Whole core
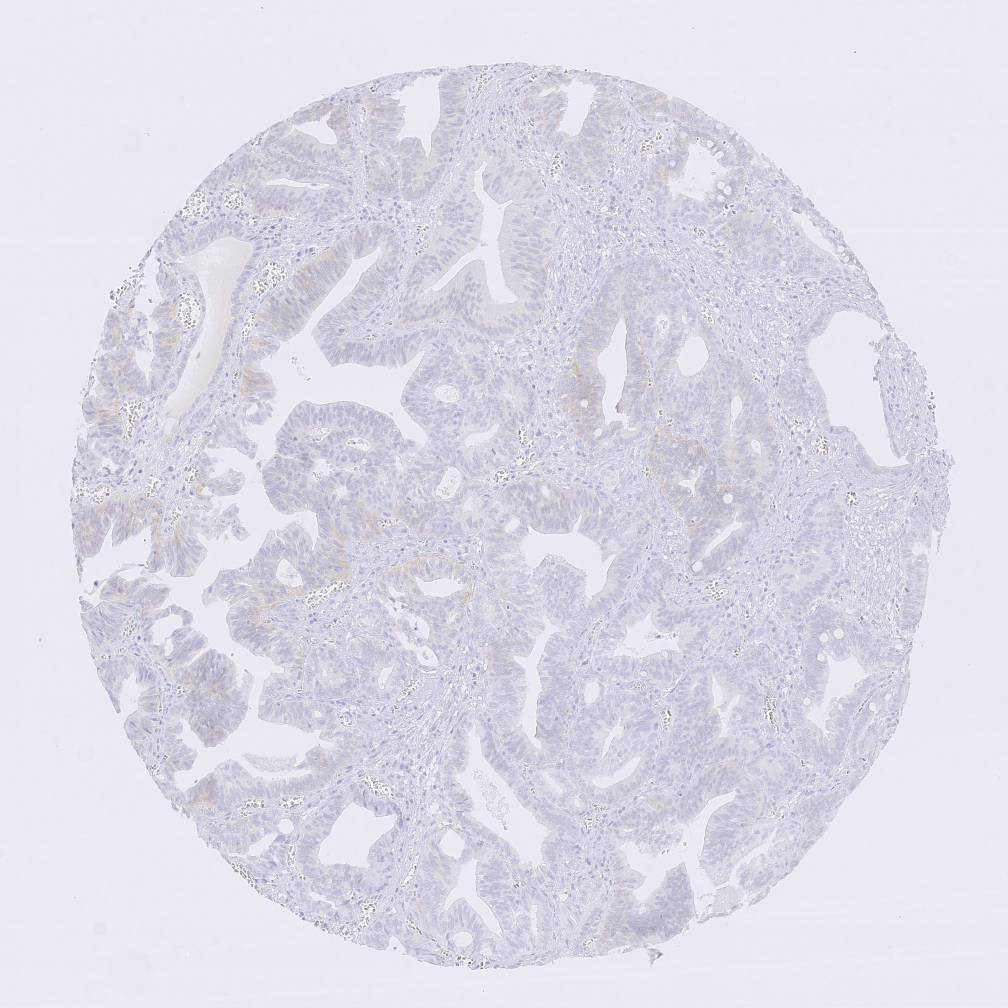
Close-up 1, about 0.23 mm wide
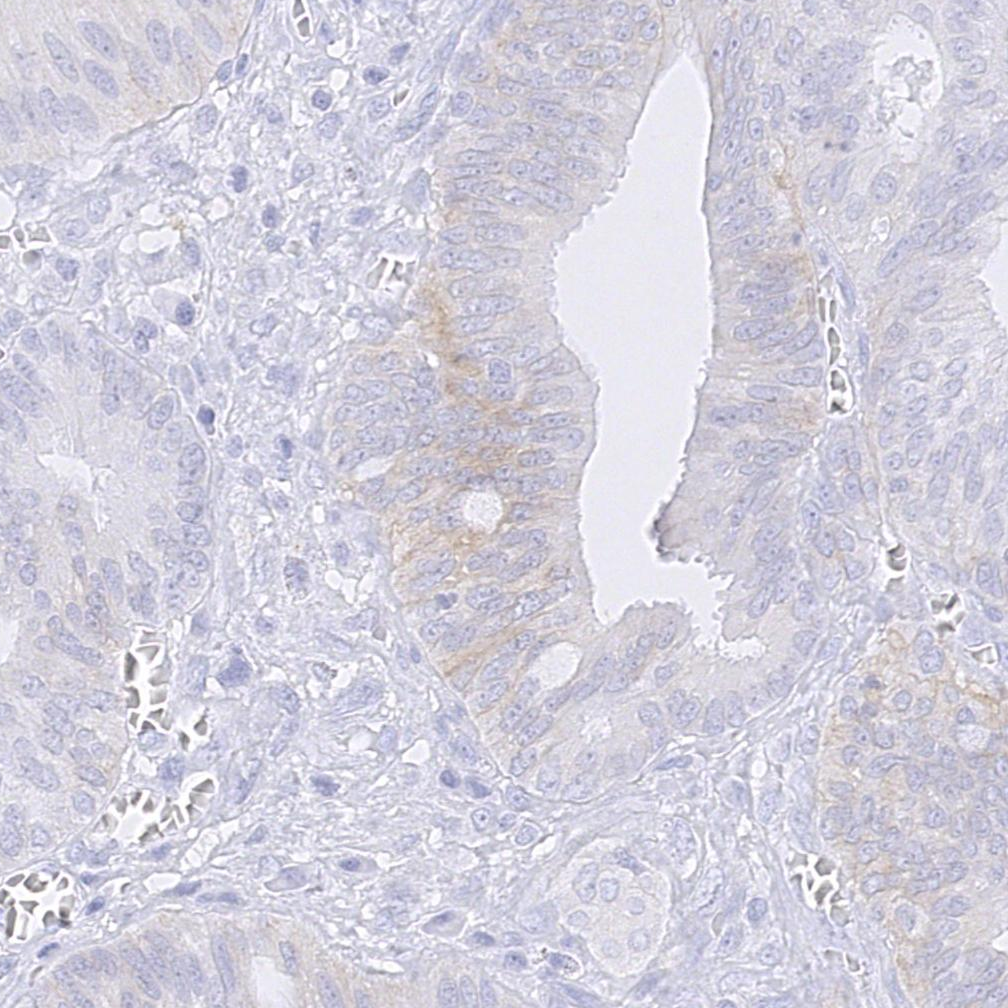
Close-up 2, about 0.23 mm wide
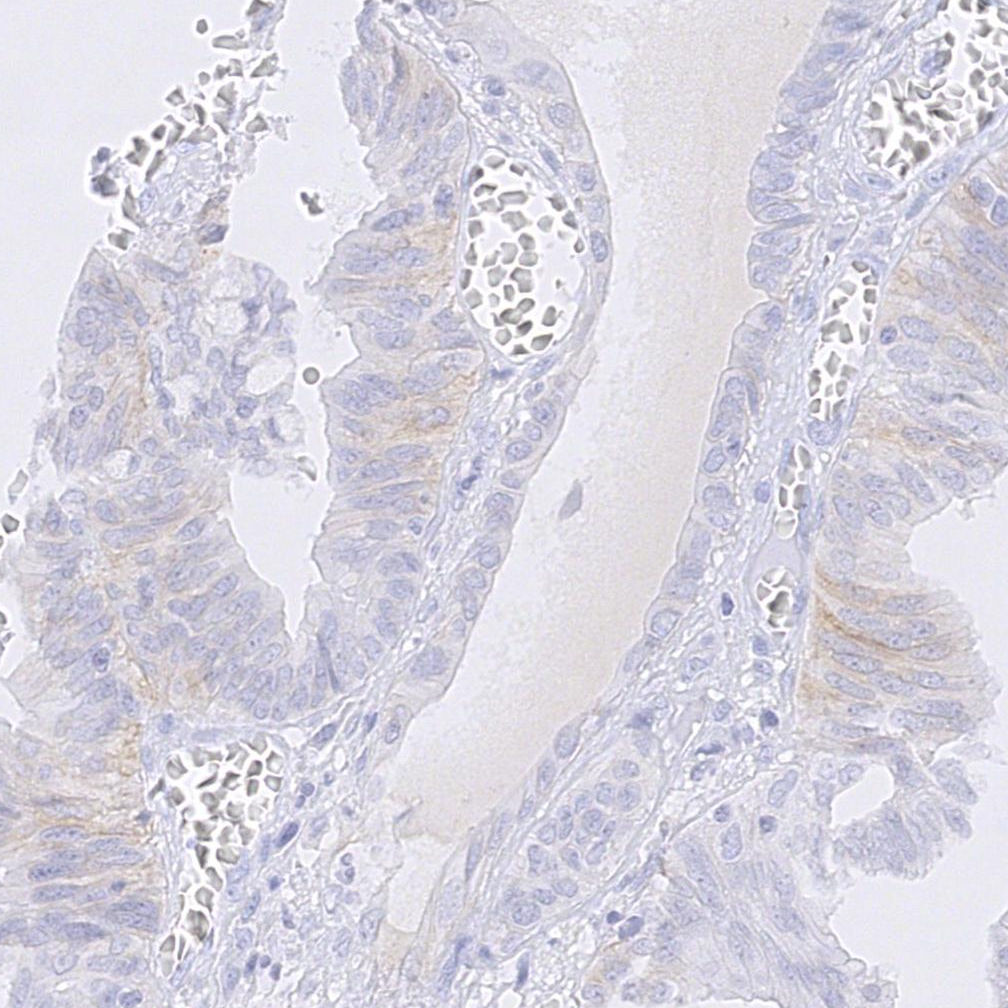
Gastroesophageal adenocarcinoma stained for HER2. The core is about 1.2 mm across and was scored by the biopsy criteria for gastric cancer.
Negative for HER2 by immunohistochemistry (score 0).